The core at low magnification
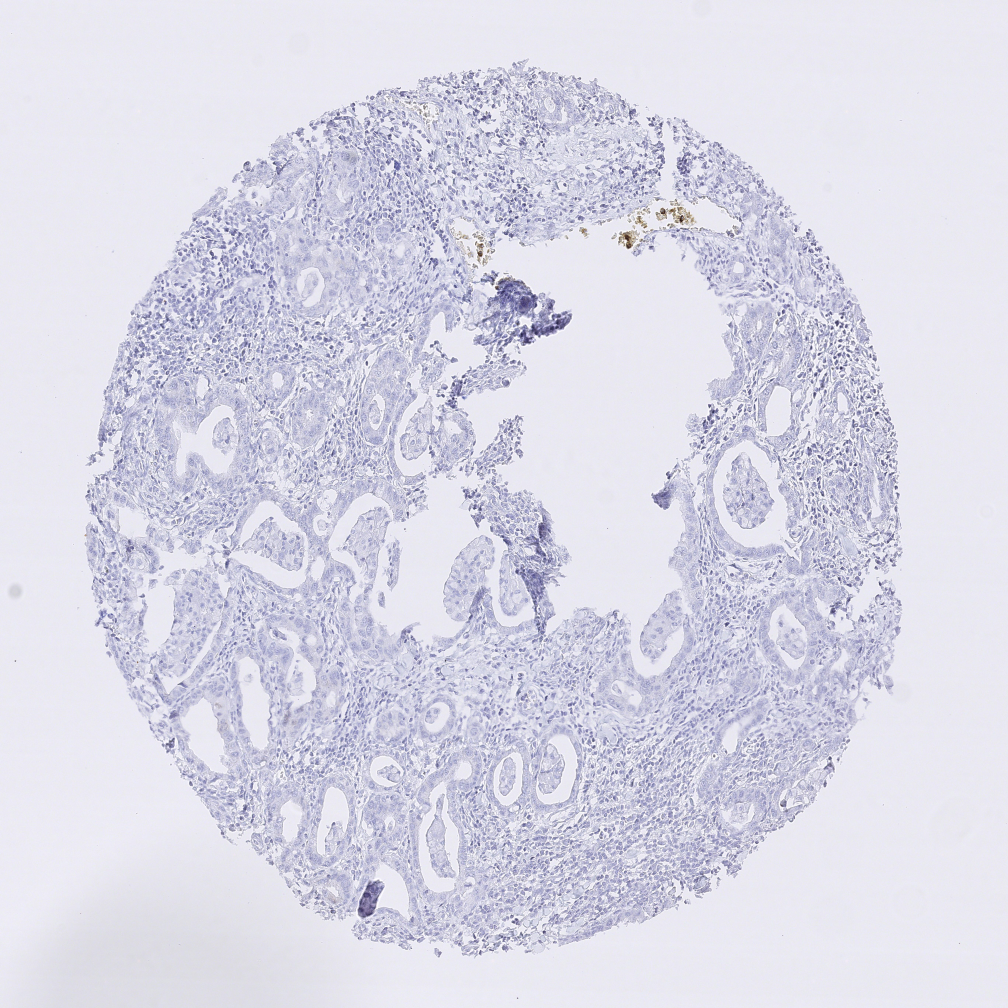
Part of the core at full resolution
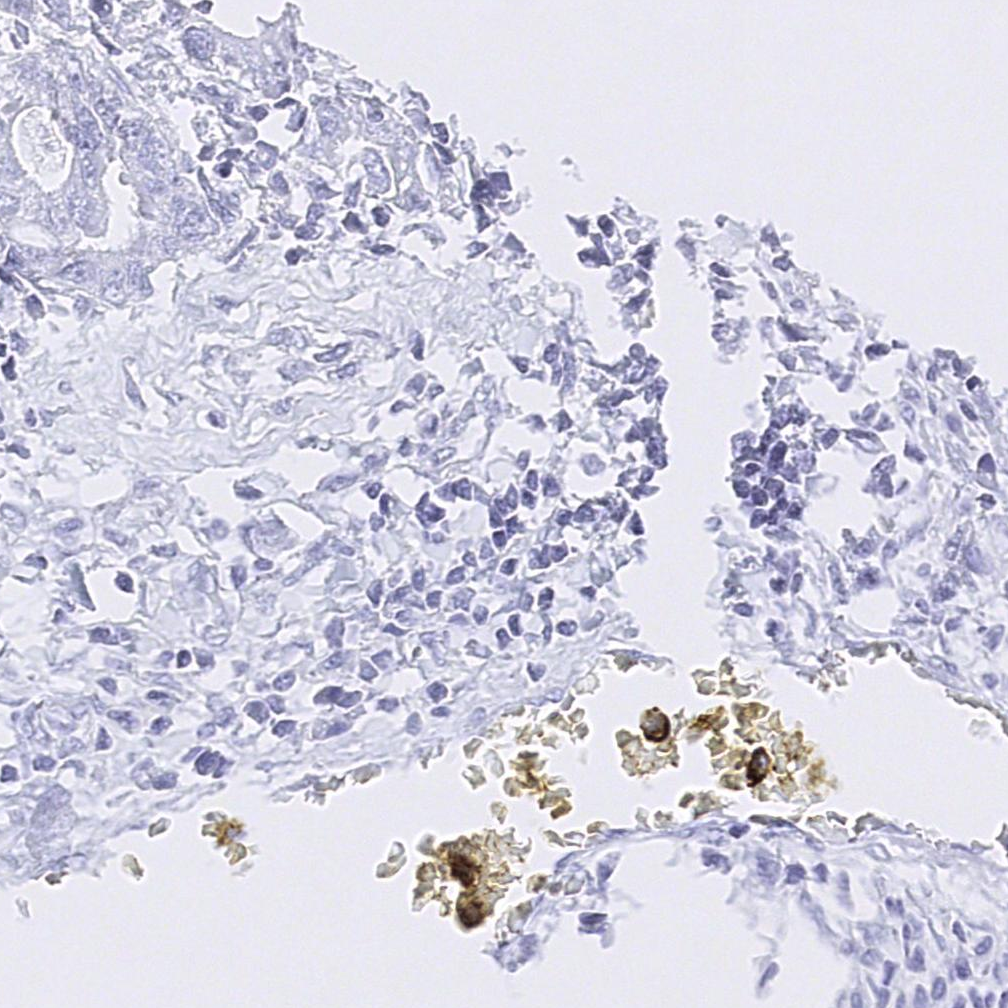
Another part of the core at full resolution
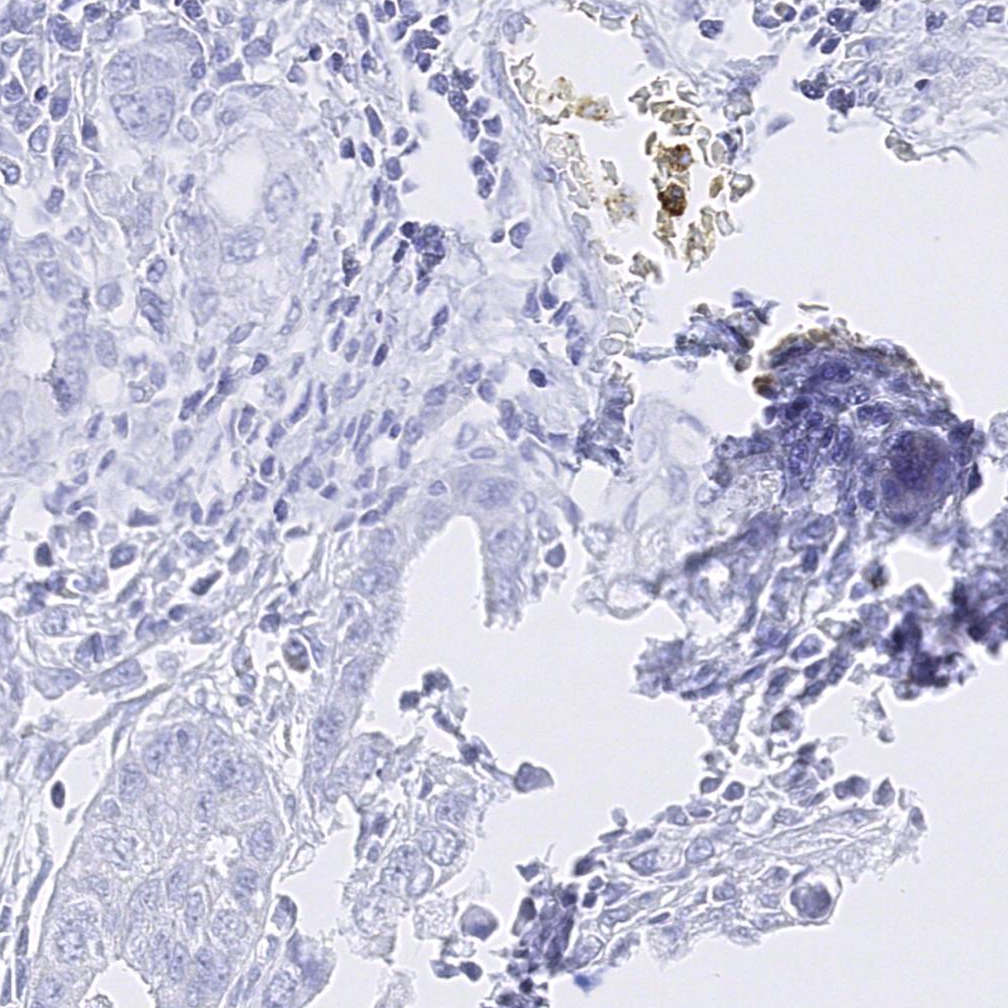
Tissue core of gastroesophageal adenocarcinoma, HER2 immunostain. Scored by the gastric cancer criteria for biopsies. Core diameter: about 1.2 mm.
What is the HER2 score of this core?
IHC score 0, defined as no membrane staining, or staining in fewer than 5 tumor cells. The result is negative.